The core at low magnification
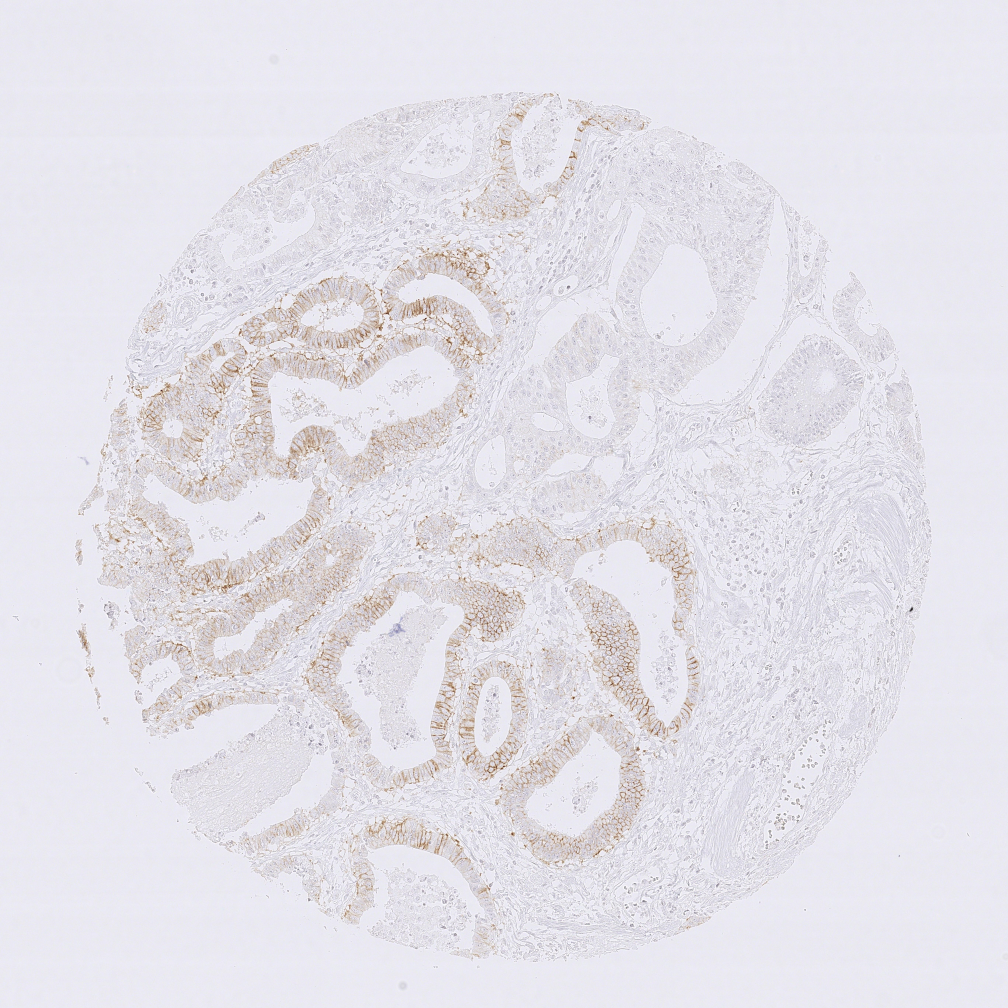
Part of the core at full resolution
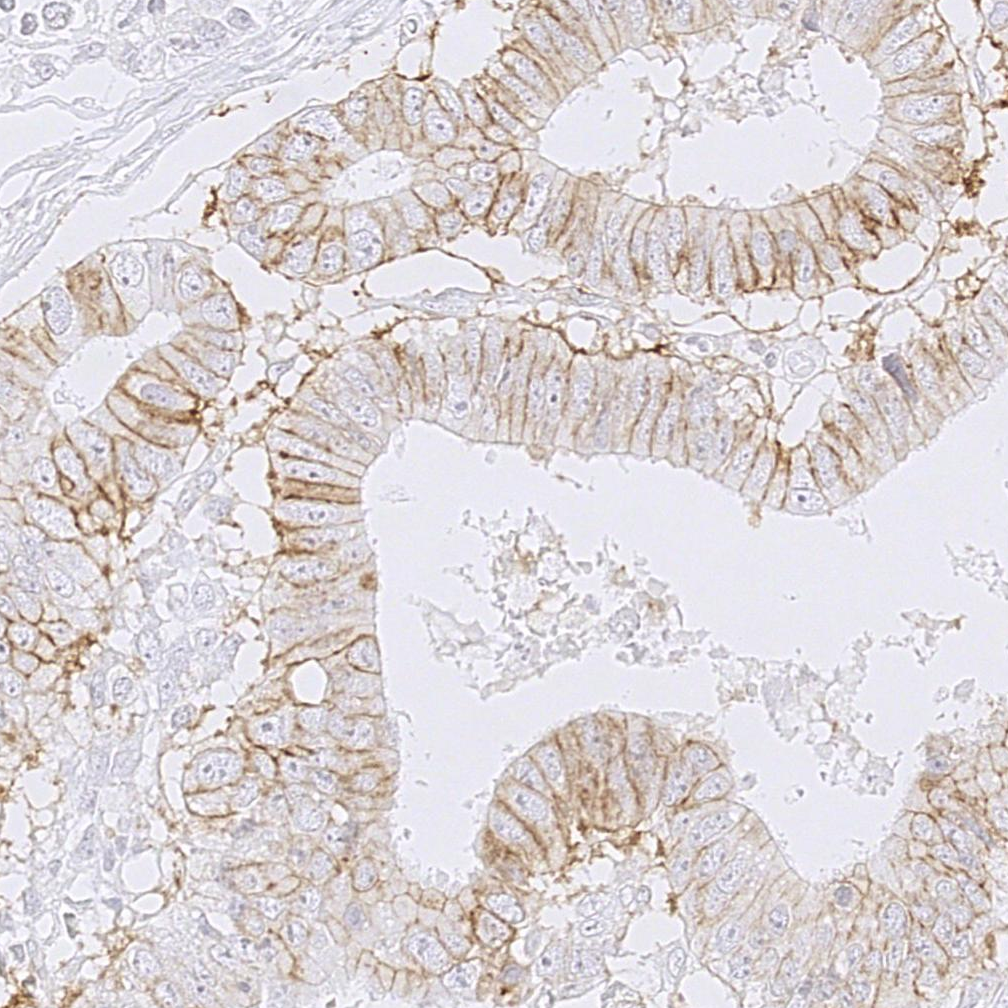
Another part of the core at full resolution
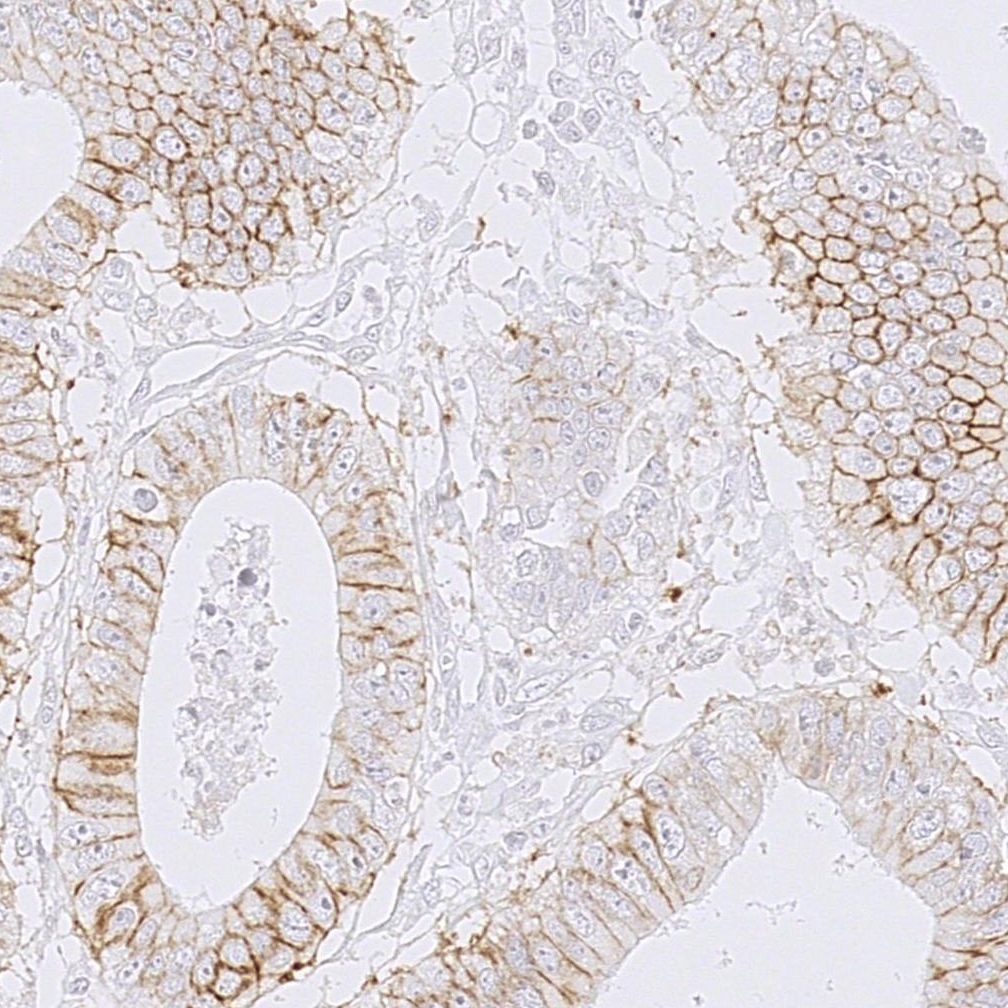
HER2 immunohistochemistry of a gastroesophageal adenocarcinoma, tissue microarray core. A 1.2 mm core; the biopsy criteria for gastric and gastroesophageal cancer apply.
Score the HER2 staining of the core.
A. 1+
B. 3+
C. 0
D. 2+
D. 2+
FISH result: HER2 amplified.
The final HER2 status is positive.